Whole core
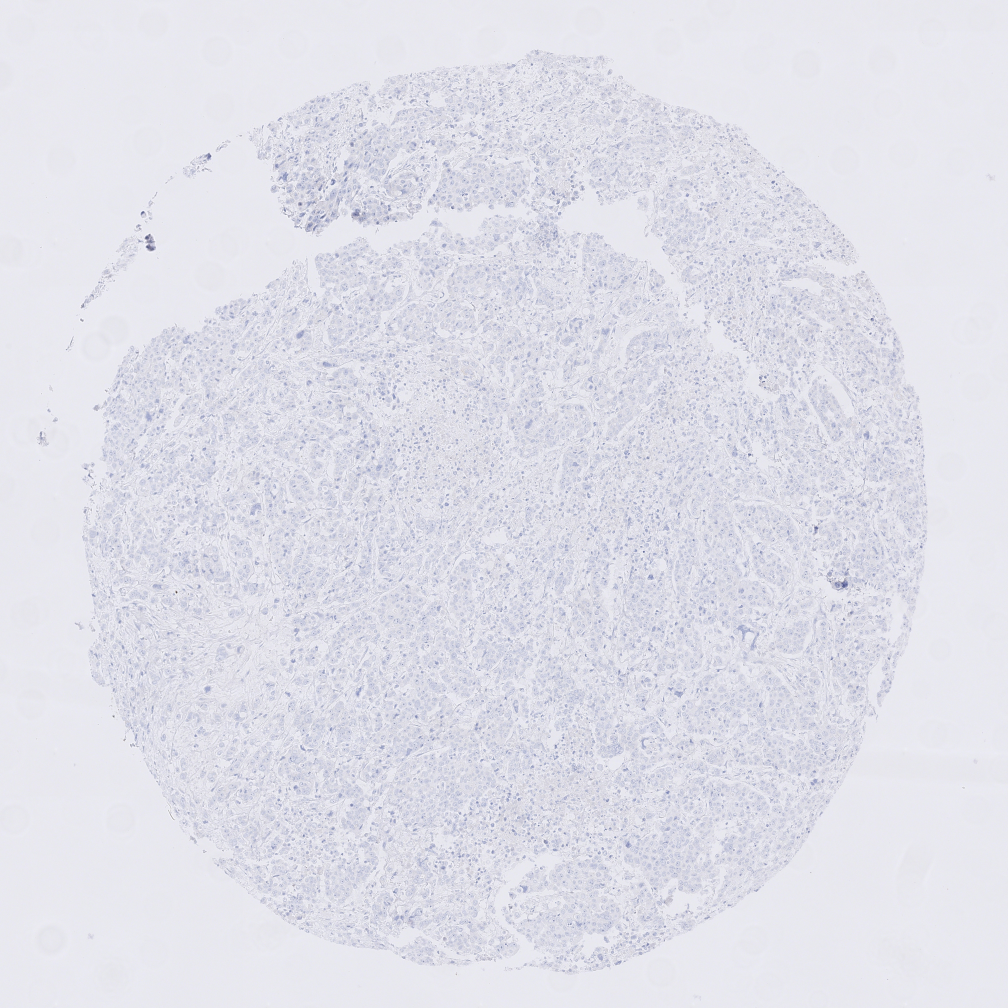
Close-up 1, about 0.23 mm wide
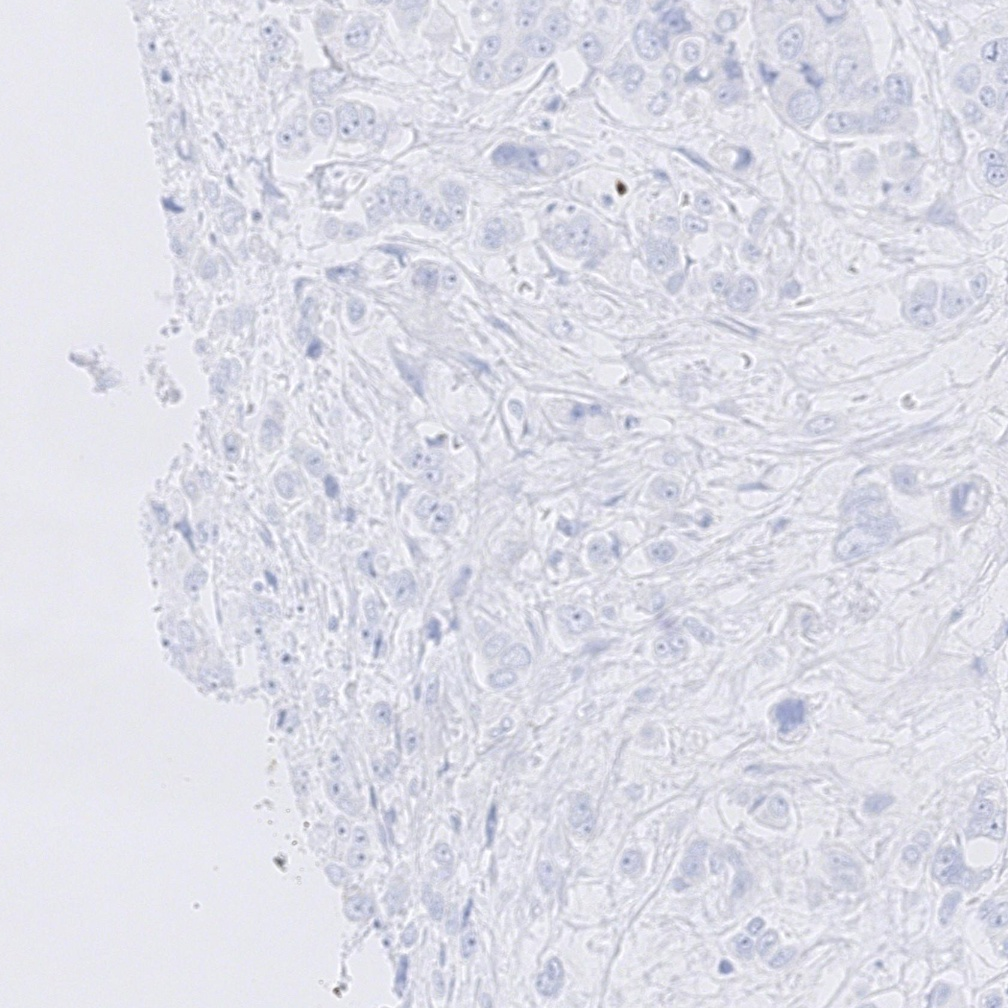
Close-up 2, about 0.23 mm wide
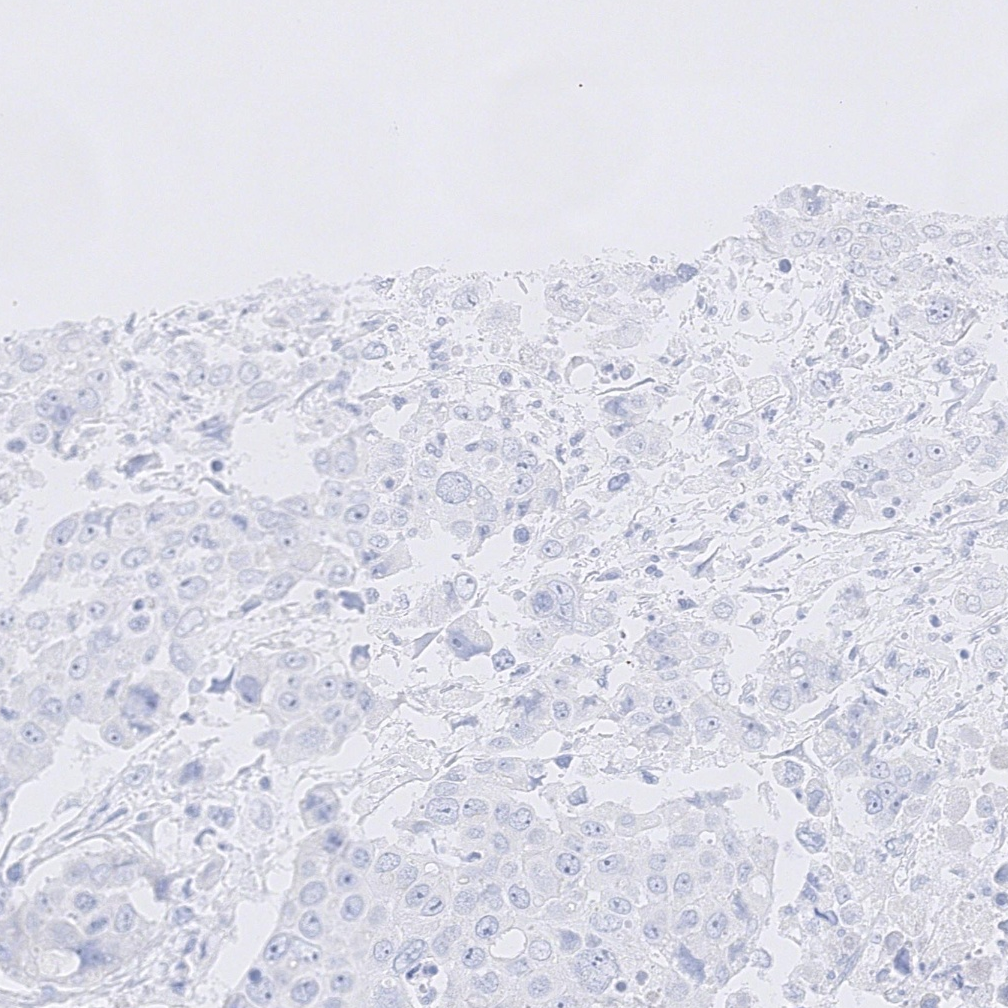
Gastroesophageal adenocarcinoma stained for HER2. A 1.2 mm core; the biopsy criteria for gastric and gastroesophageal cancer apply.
HER2 status: negative